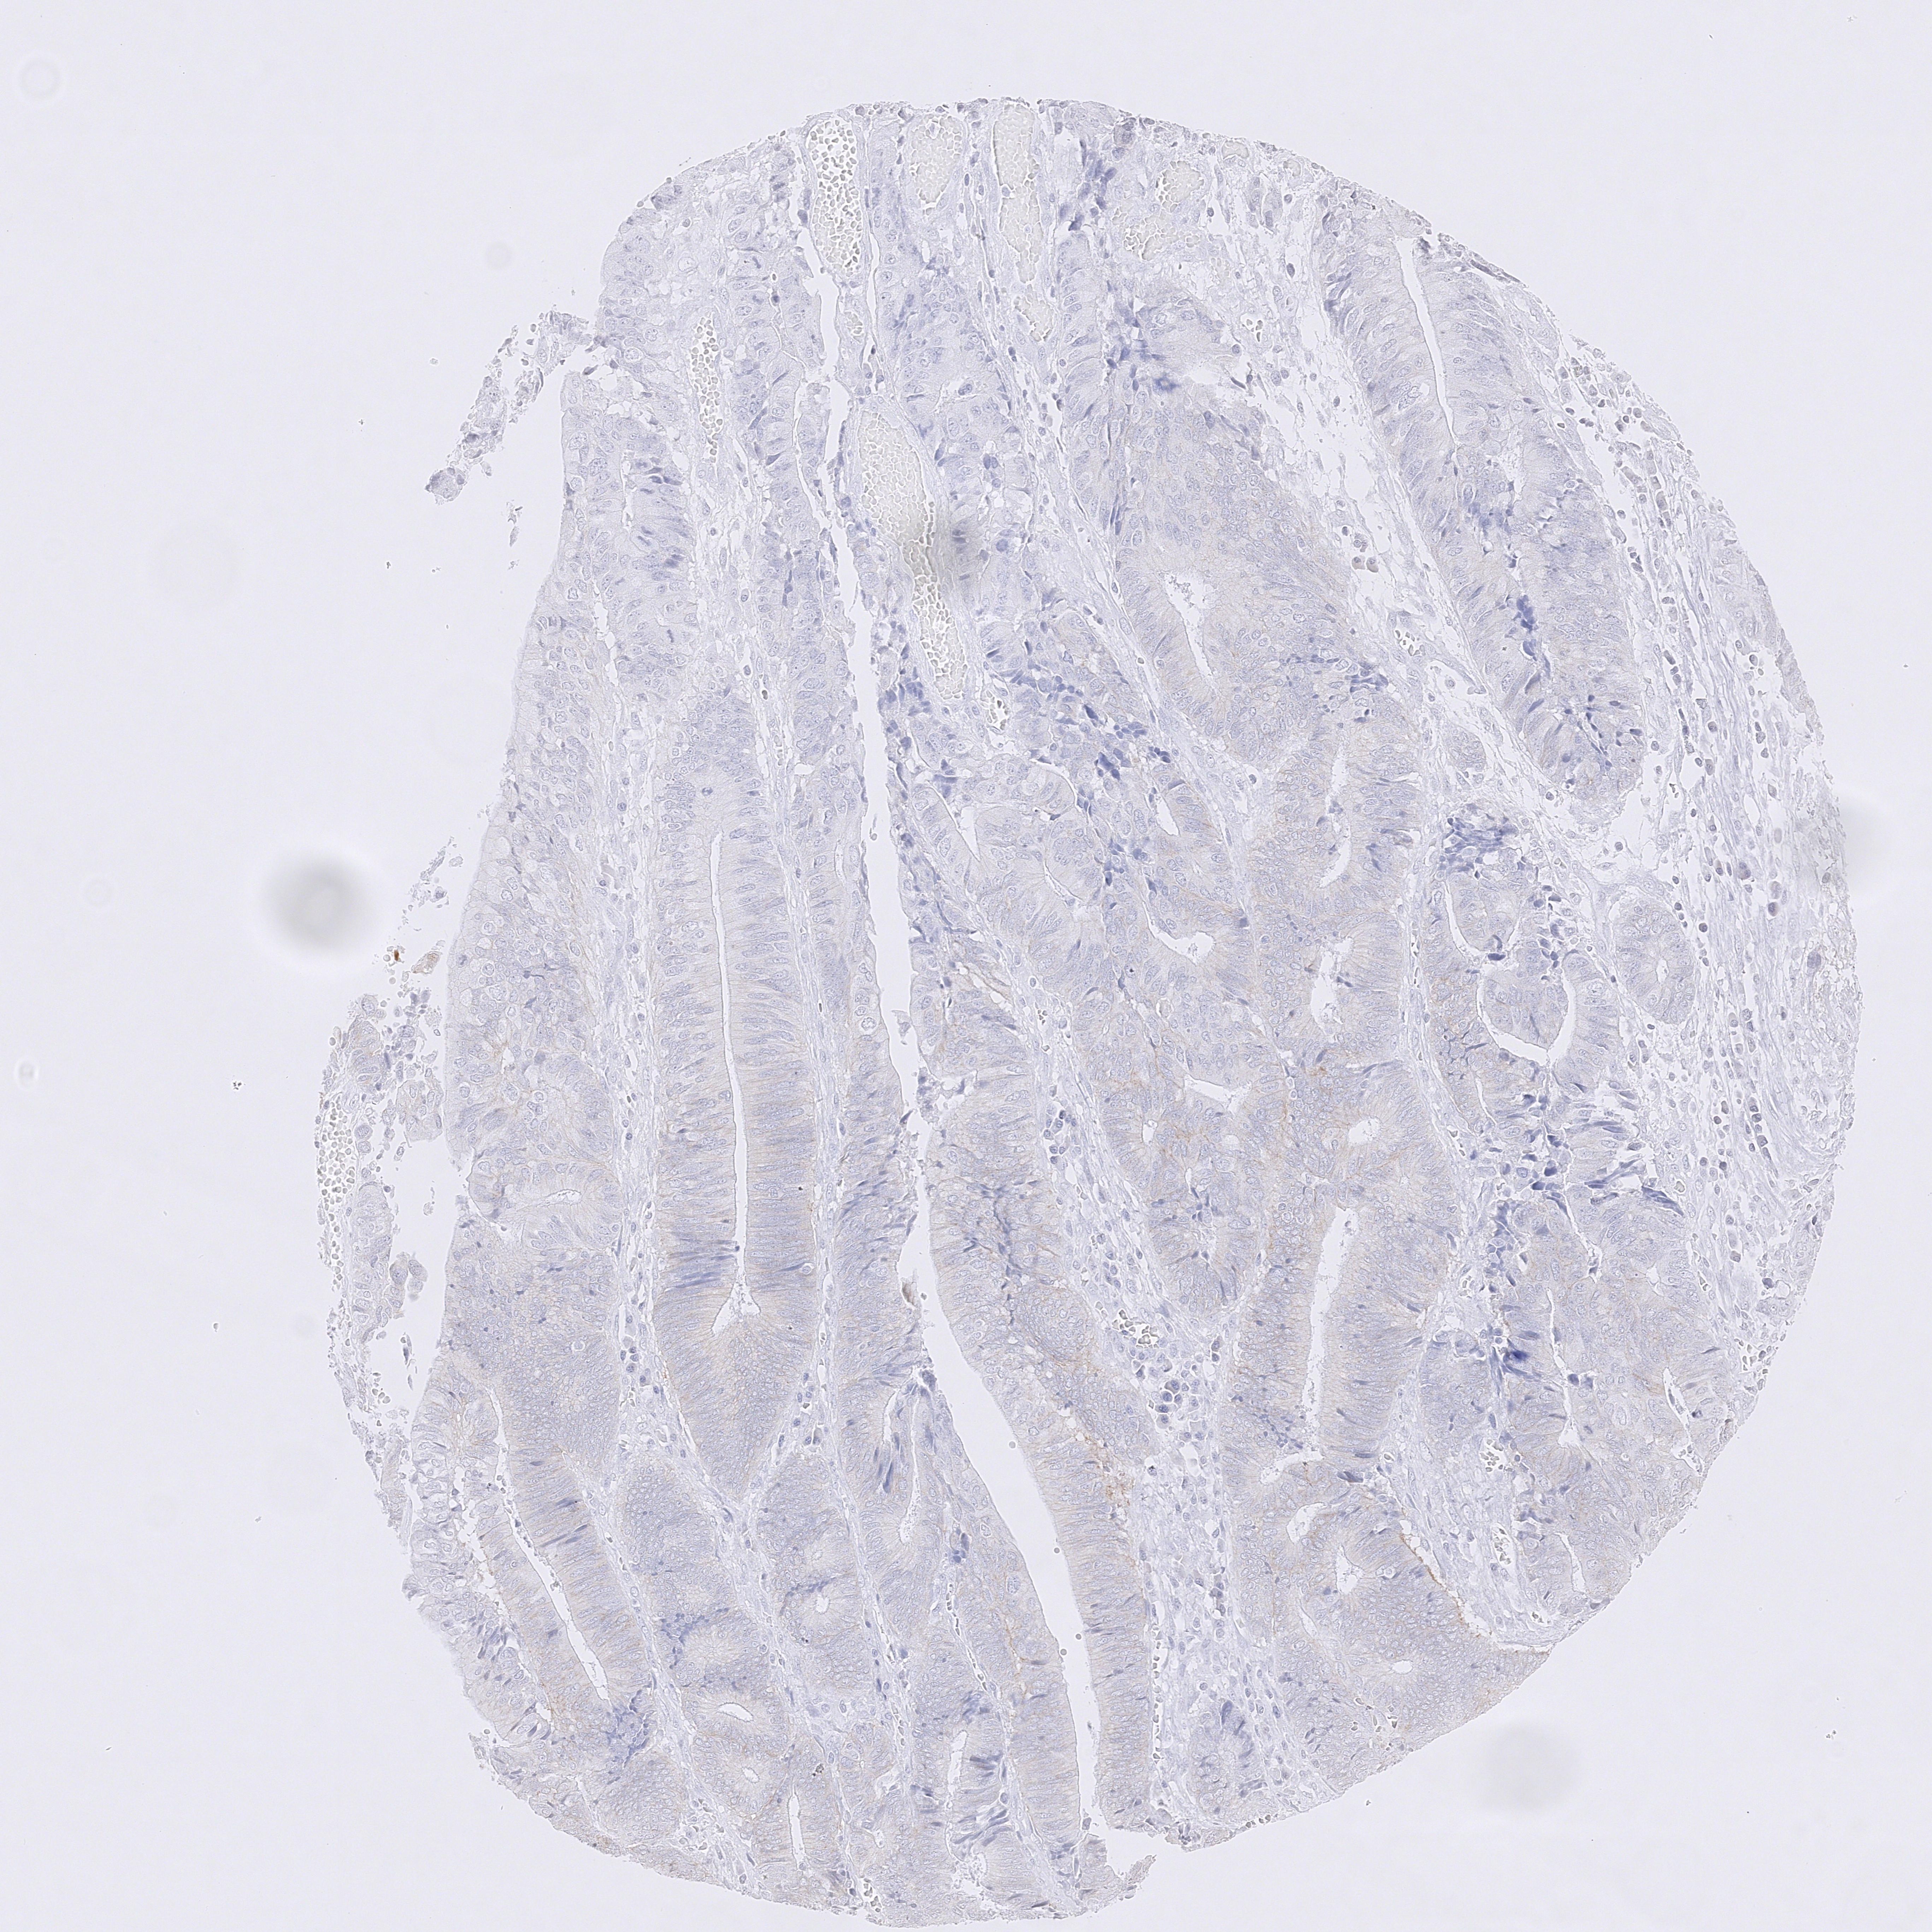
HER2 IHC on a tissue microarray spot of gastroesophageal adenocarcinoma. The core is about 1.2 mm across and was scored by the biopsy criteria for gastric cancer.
HER2 score: 0
Interpretation: negative